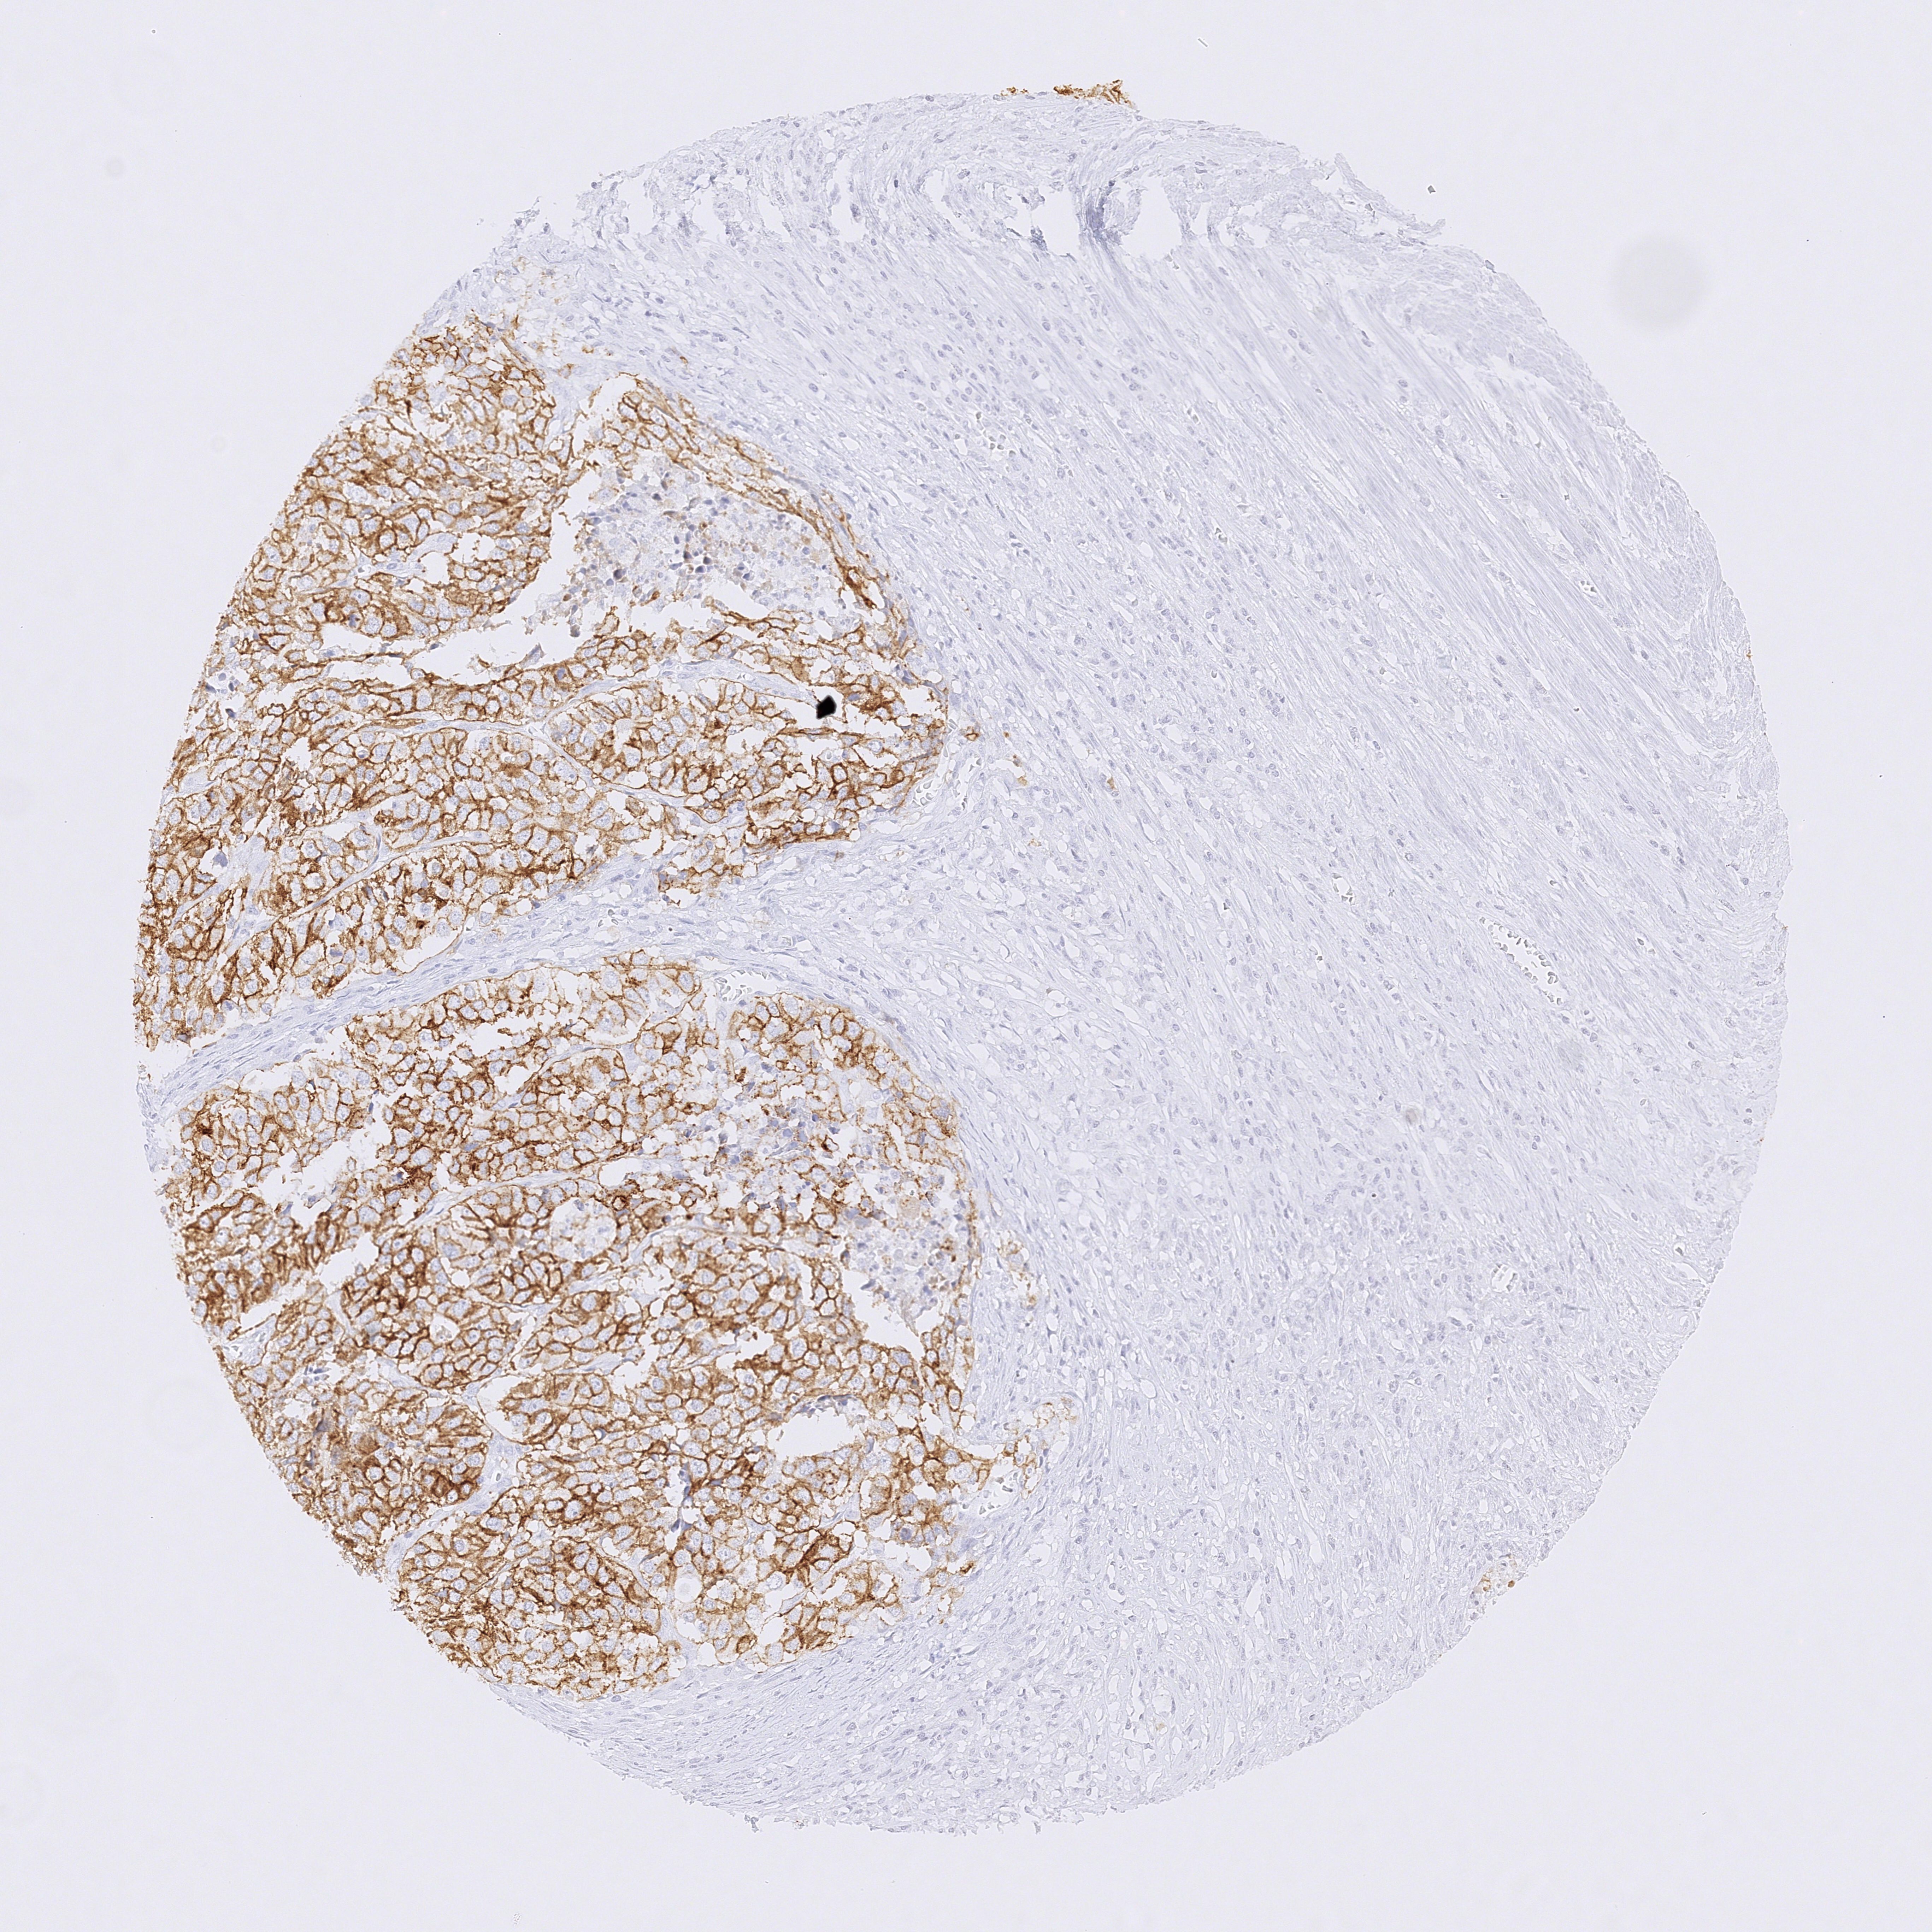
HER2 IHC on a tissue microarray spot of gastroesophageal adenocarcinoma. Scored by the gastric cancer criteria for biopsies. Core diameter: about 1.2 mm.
Score 3+, which is positive.